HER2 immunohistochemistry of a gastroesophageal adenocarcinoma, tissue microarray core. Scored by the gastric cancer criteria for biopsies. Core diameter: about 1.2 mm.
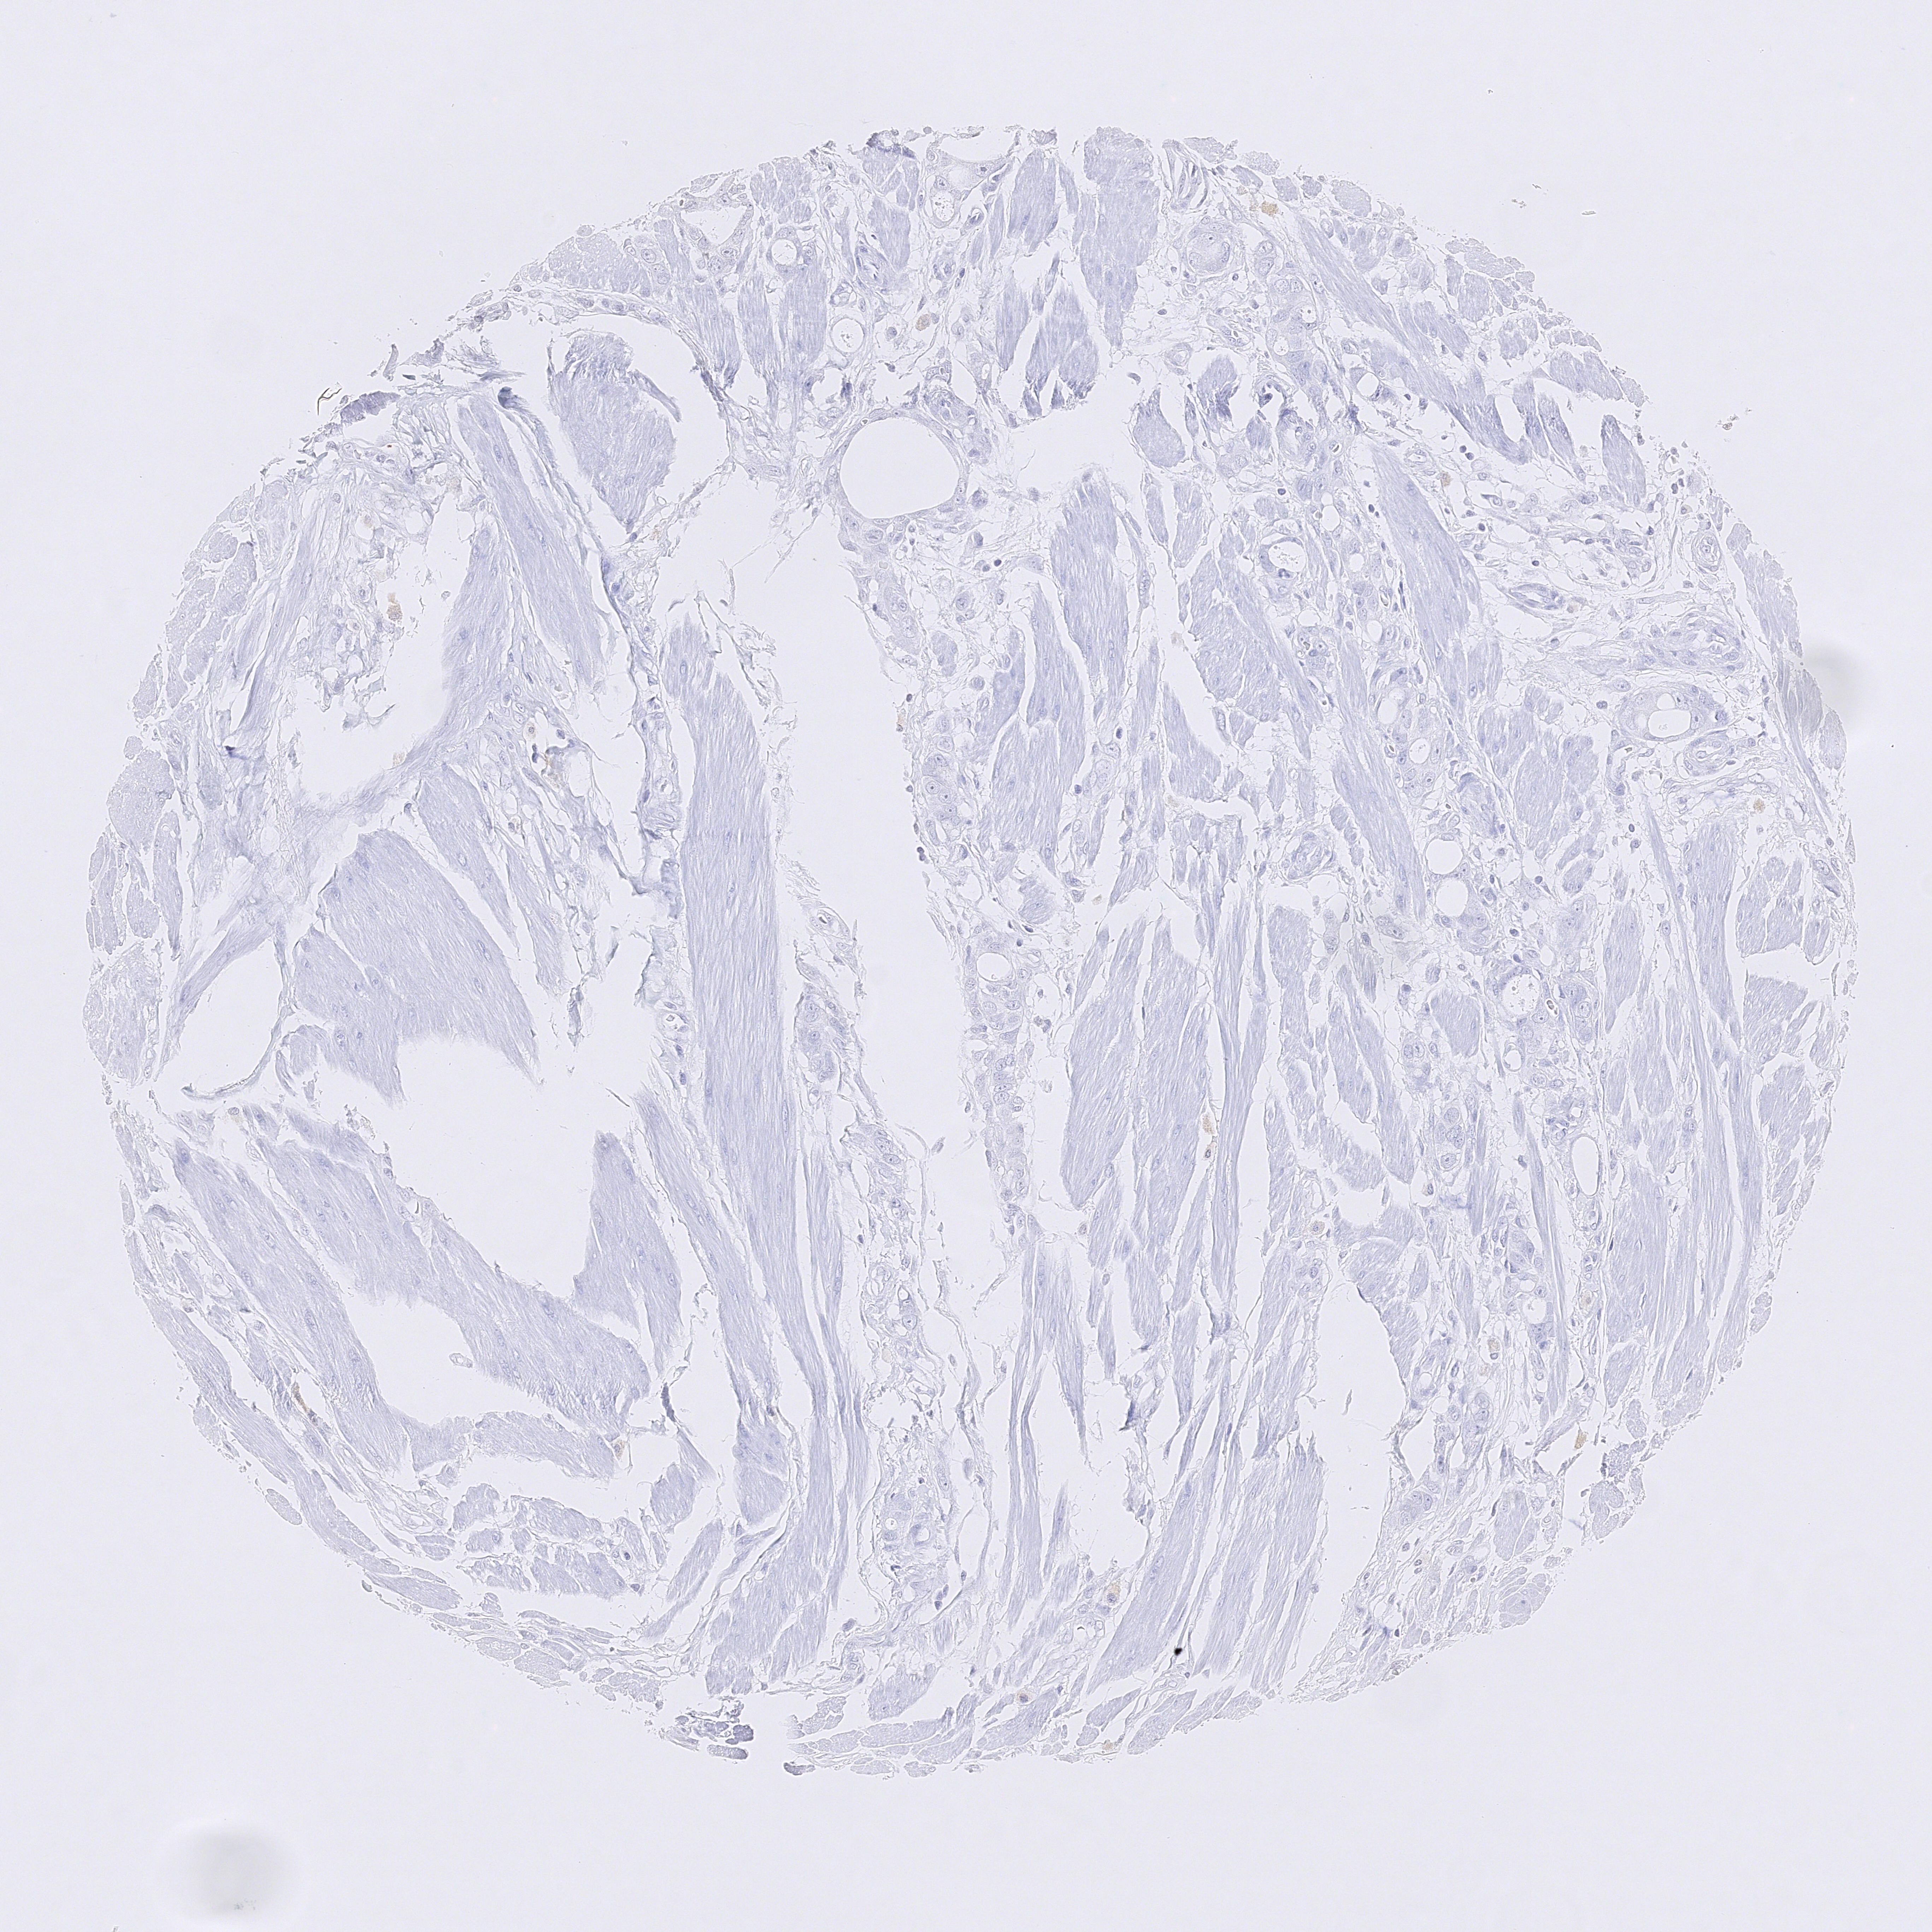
IHC score: 0
Interpretation: negative